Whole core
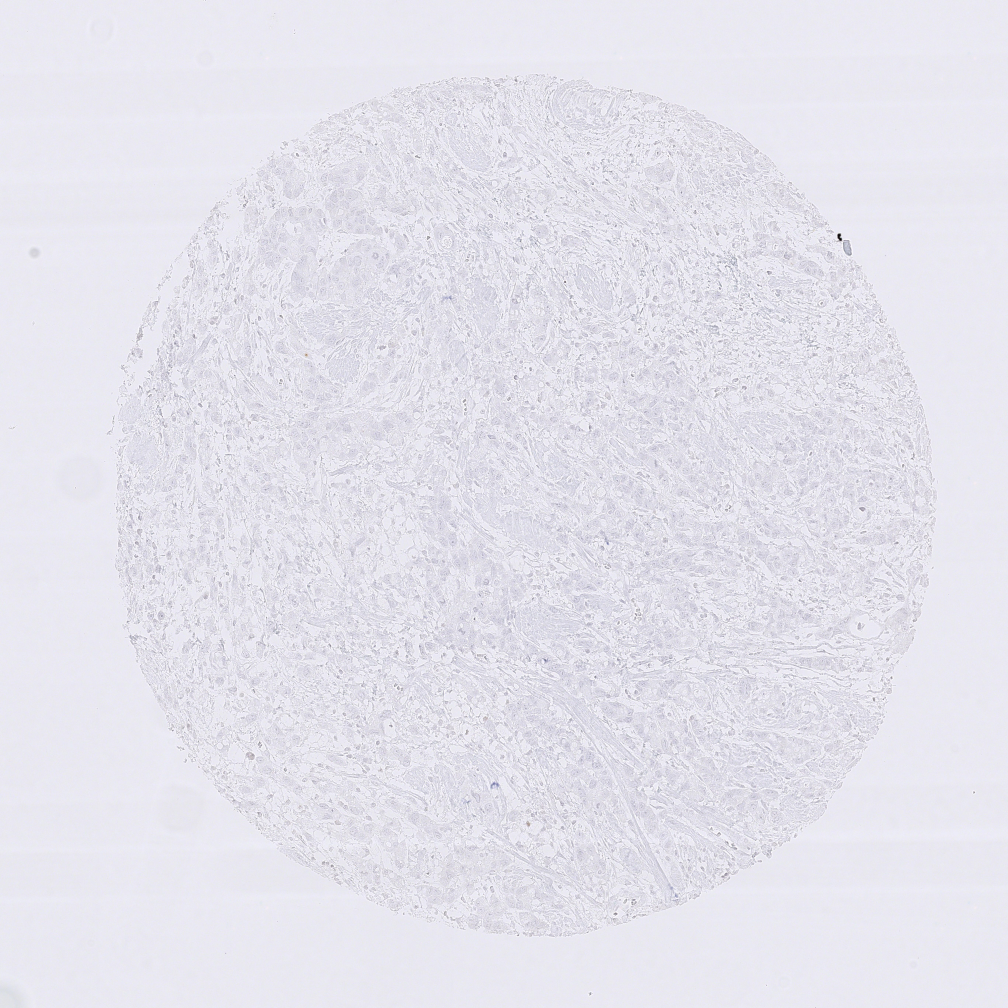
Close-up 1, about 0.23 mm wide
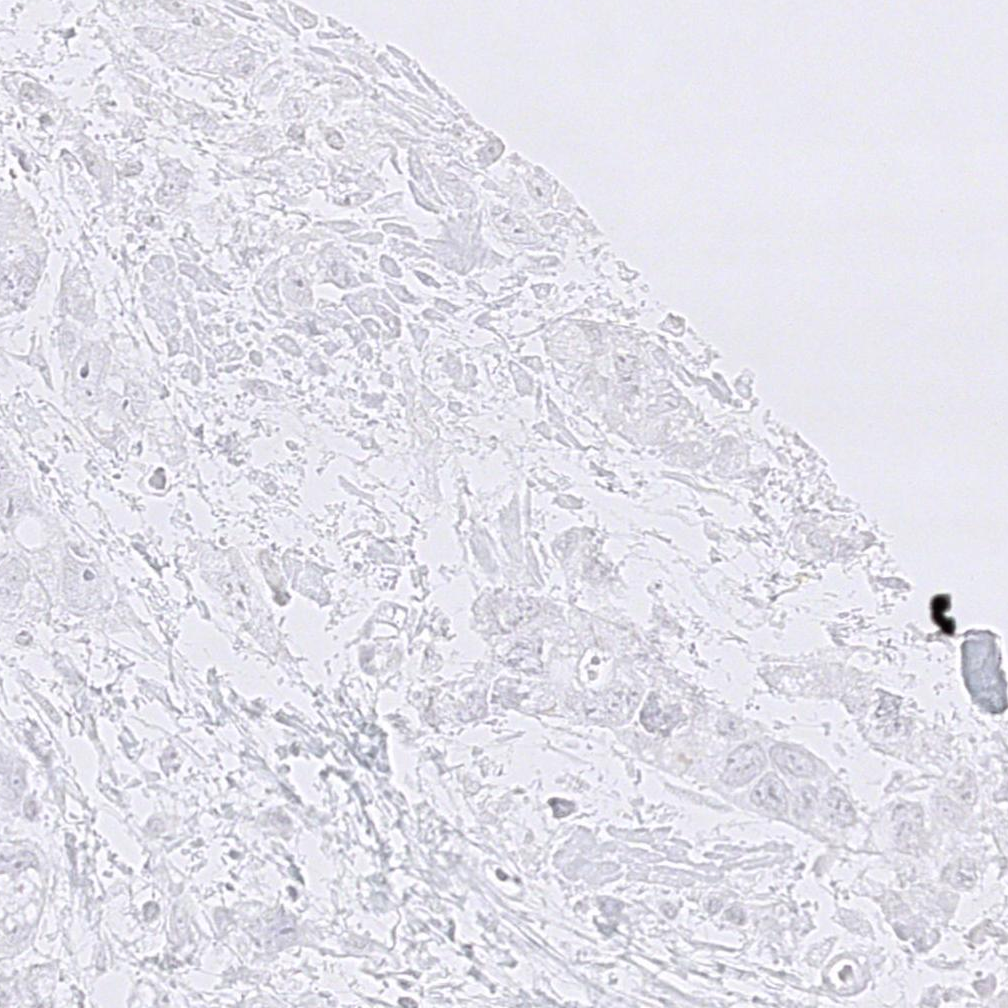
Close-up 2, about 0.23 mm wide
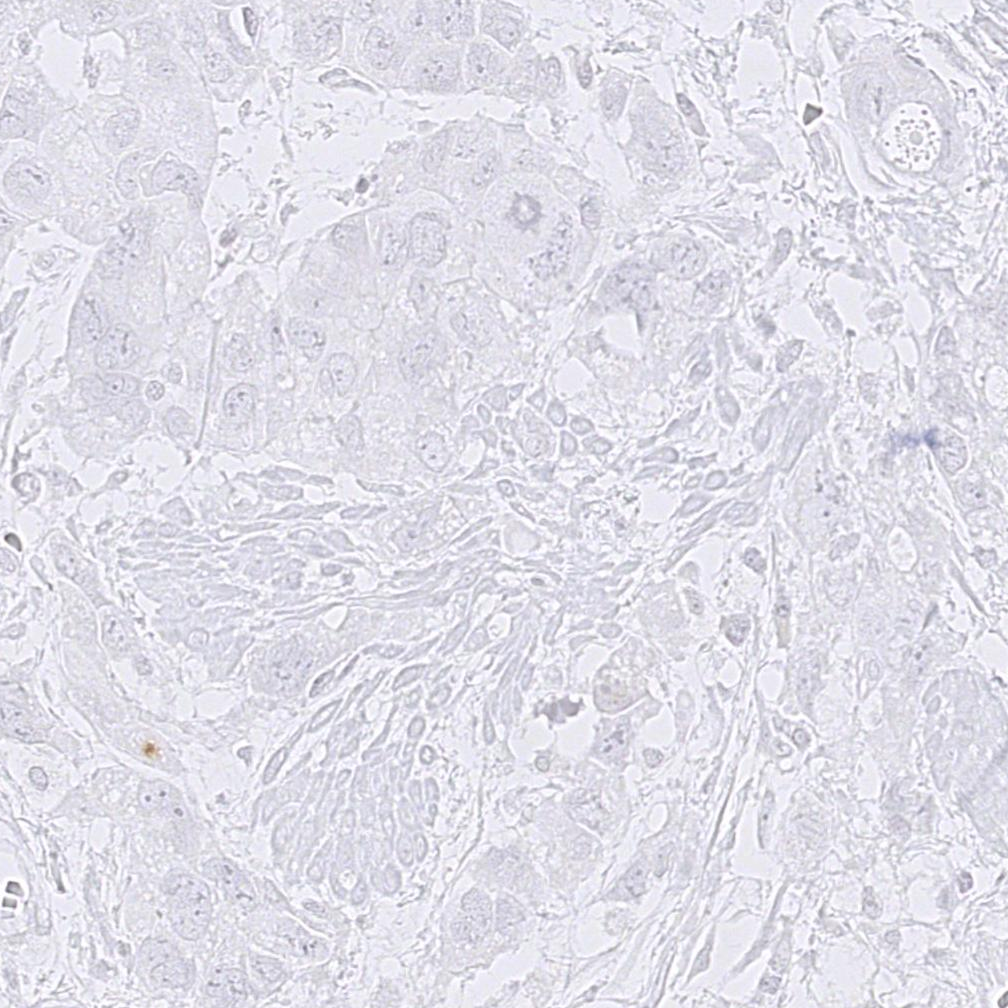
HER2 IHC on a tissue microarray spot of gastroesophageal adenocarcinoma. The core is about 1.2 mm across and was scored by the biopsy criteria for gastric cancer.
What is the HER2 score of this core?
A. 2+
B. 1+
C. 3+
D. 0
D. 0